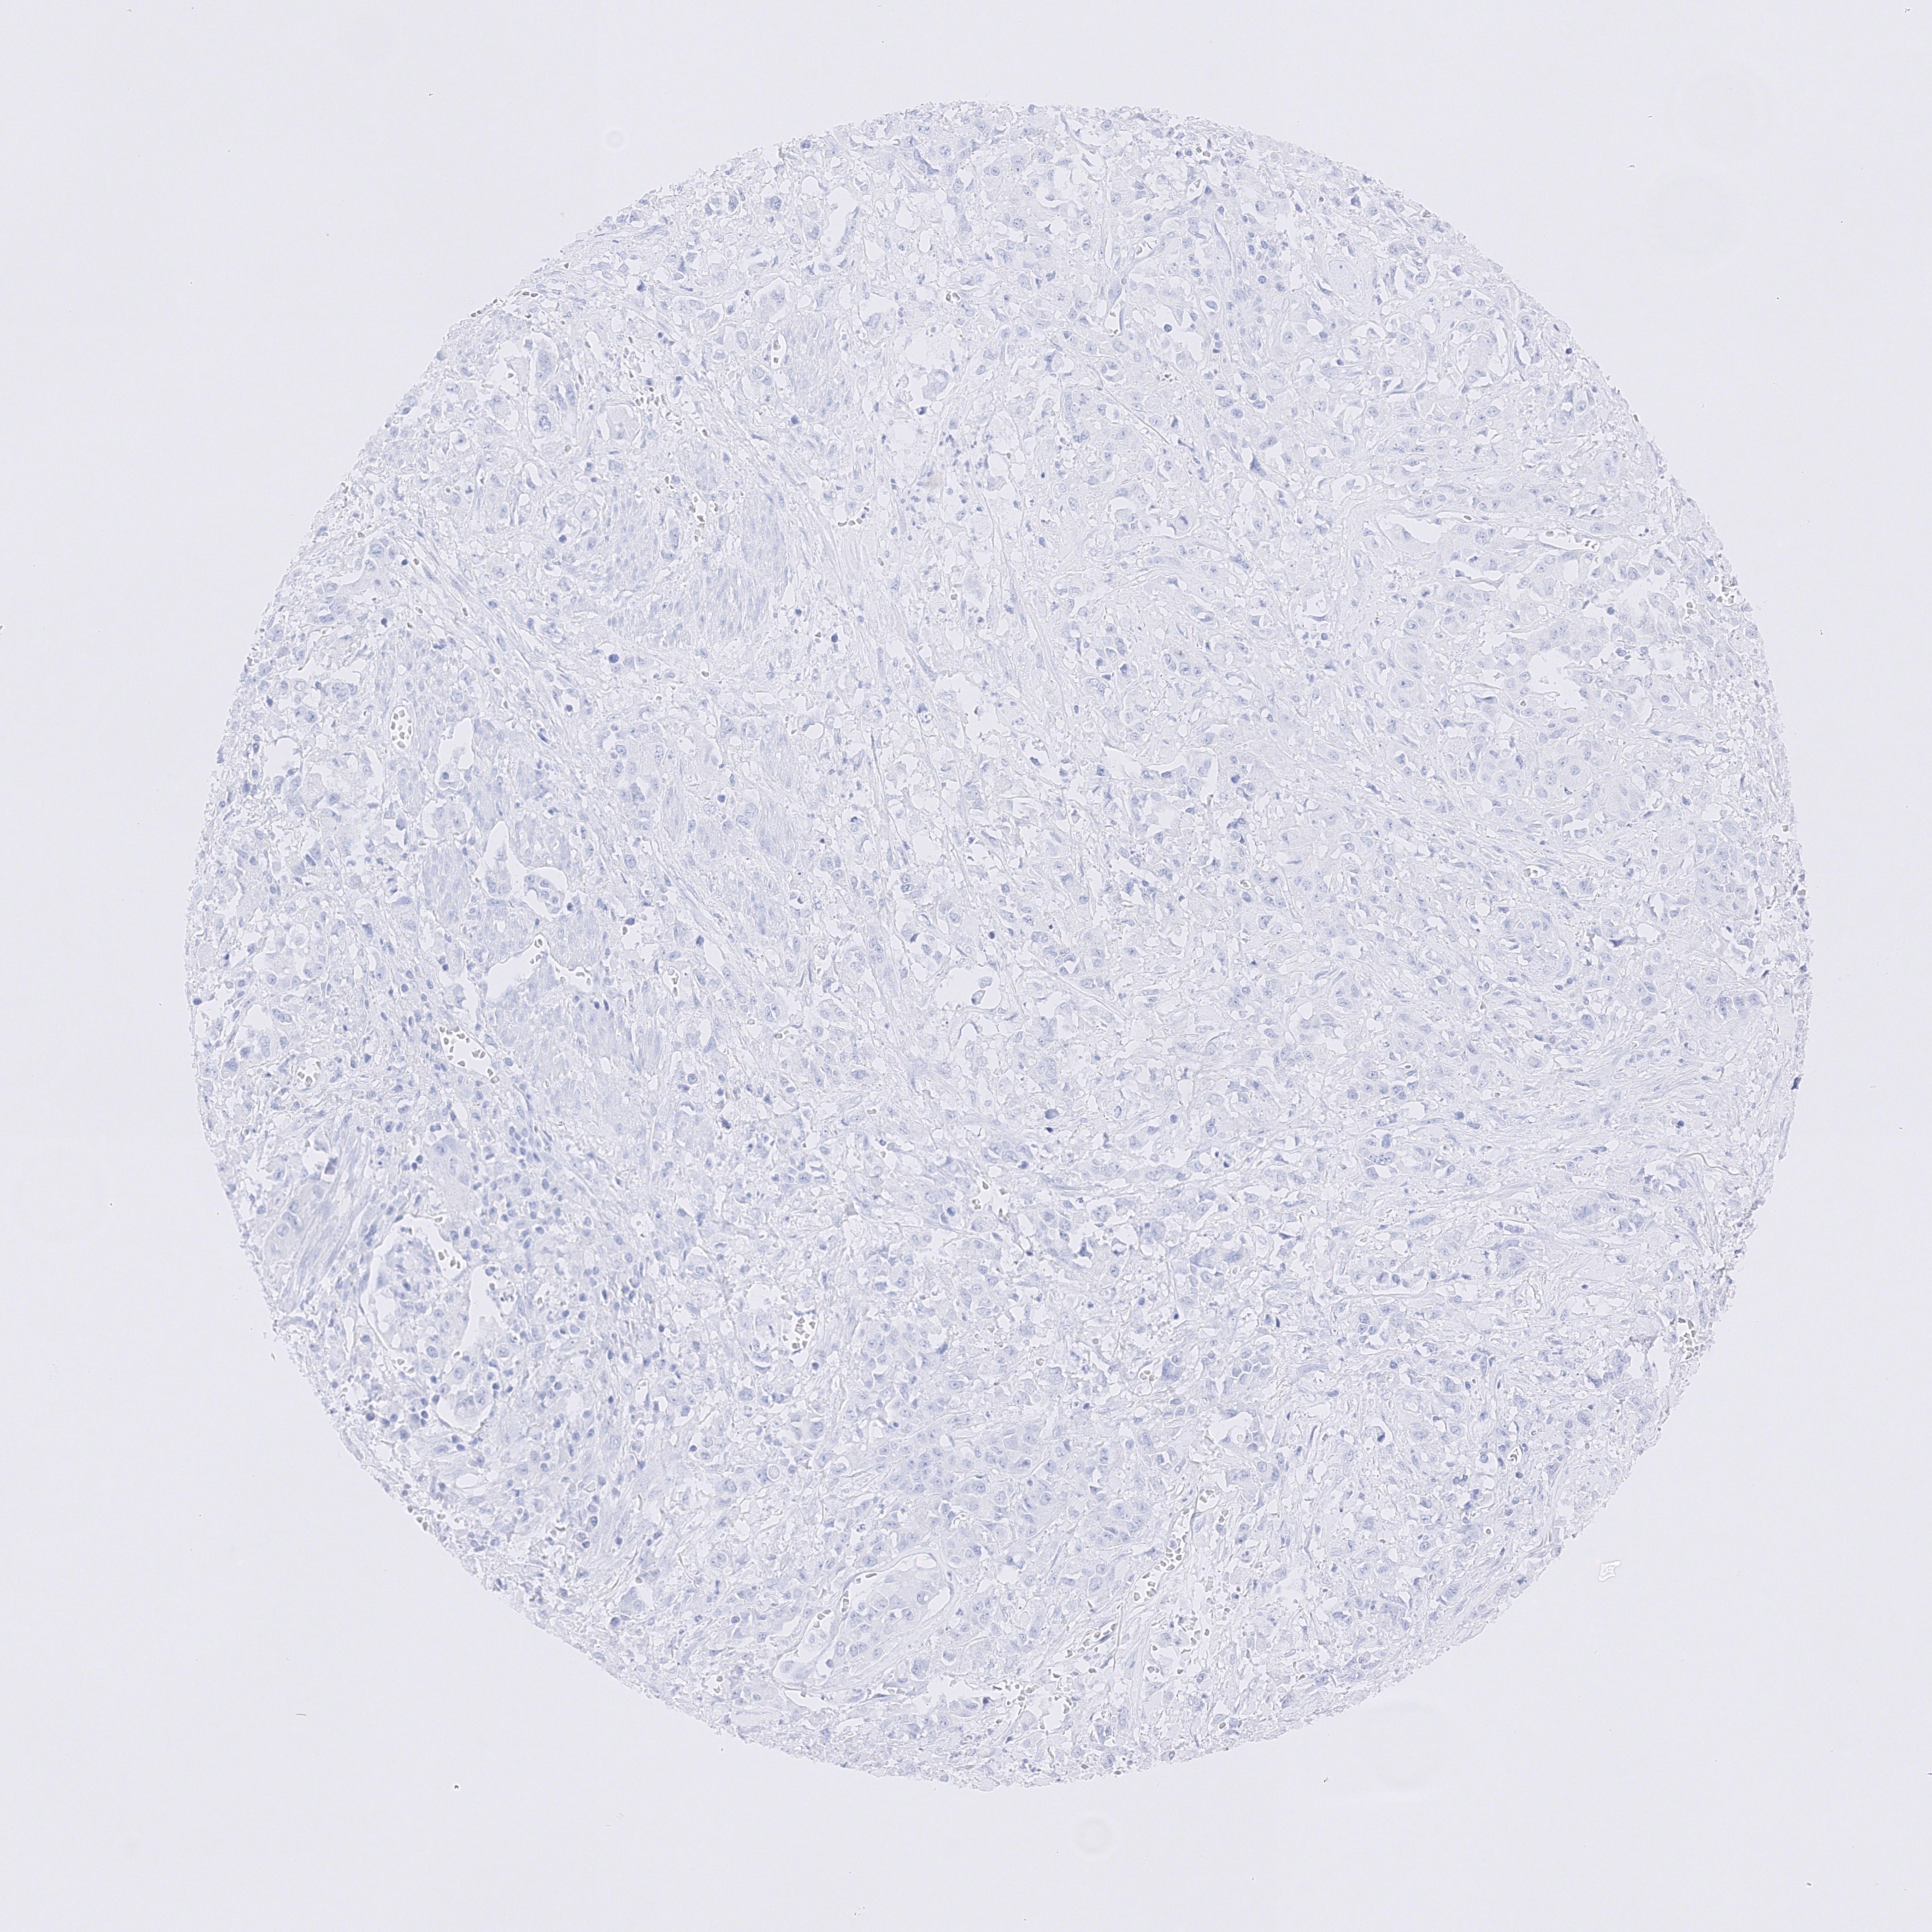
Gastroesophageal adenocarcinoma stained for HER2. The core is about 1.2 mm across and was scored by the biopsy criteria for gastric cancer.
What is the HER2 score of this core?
HER2 score 0, negative.